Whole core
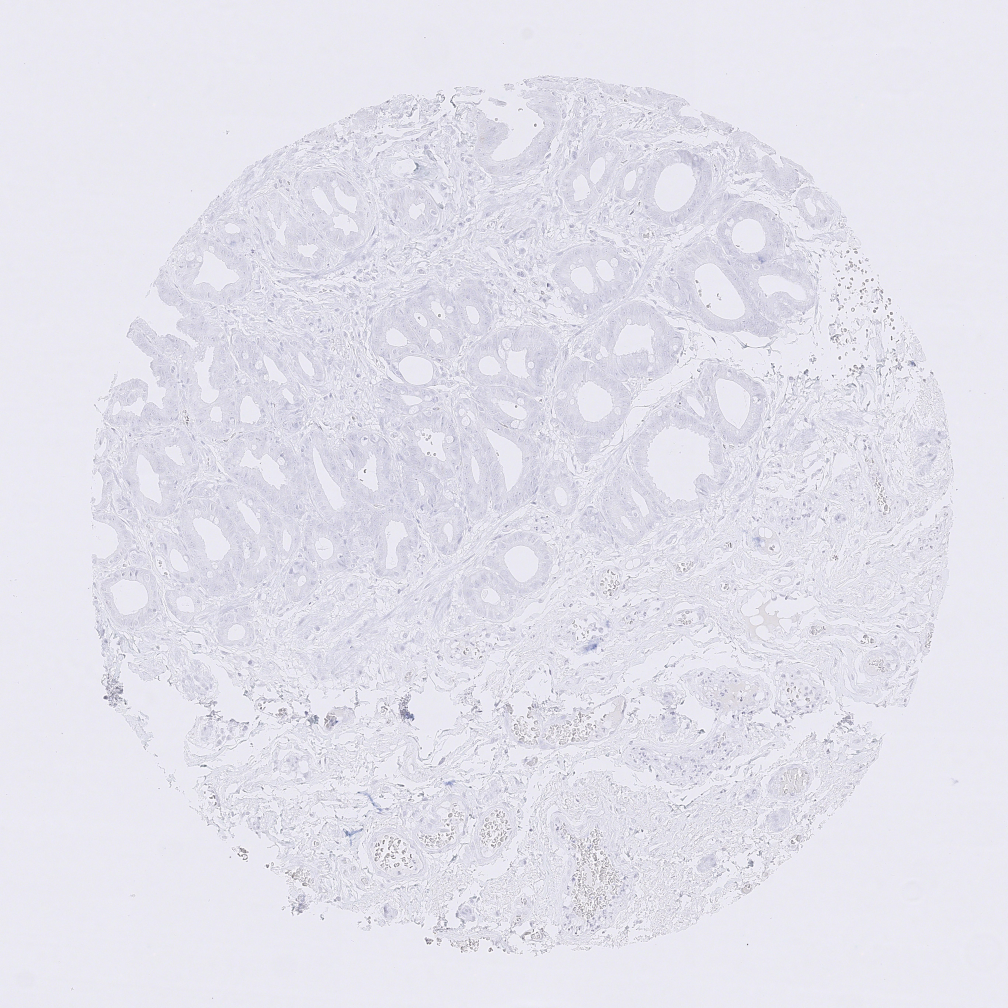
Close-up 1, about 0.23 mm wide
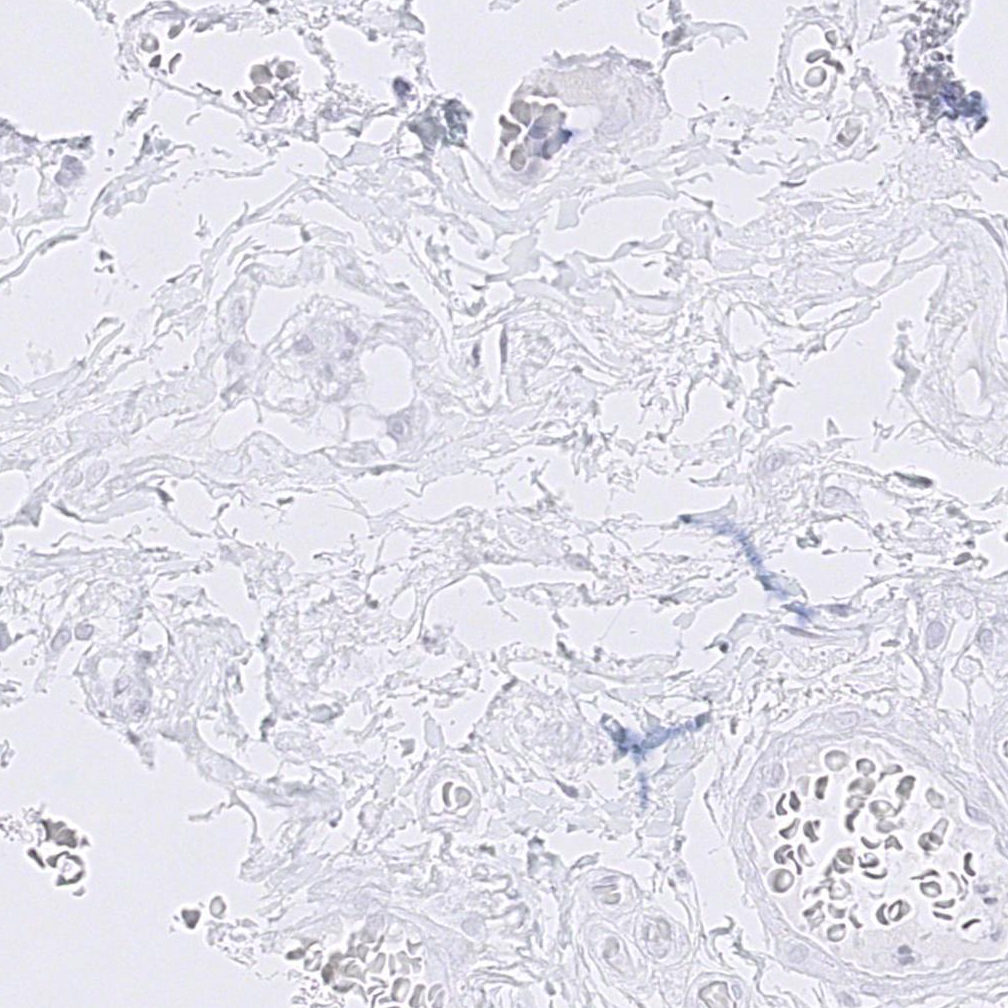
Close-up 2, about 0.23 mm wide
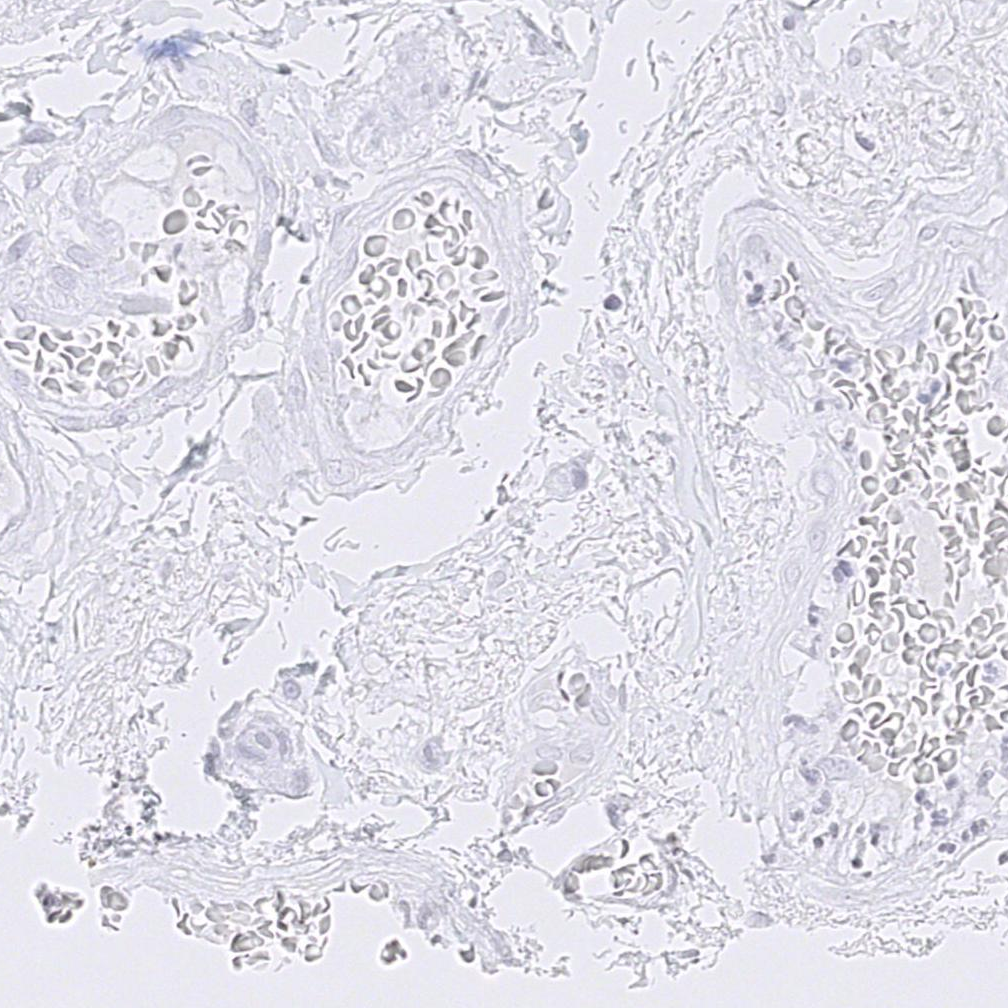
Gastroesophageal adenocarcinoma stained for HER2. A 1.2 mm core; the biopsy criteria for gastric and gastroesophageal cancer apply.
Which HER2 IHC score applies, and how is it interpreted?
Negative for HER2 by immunohistochemistry (score 0).